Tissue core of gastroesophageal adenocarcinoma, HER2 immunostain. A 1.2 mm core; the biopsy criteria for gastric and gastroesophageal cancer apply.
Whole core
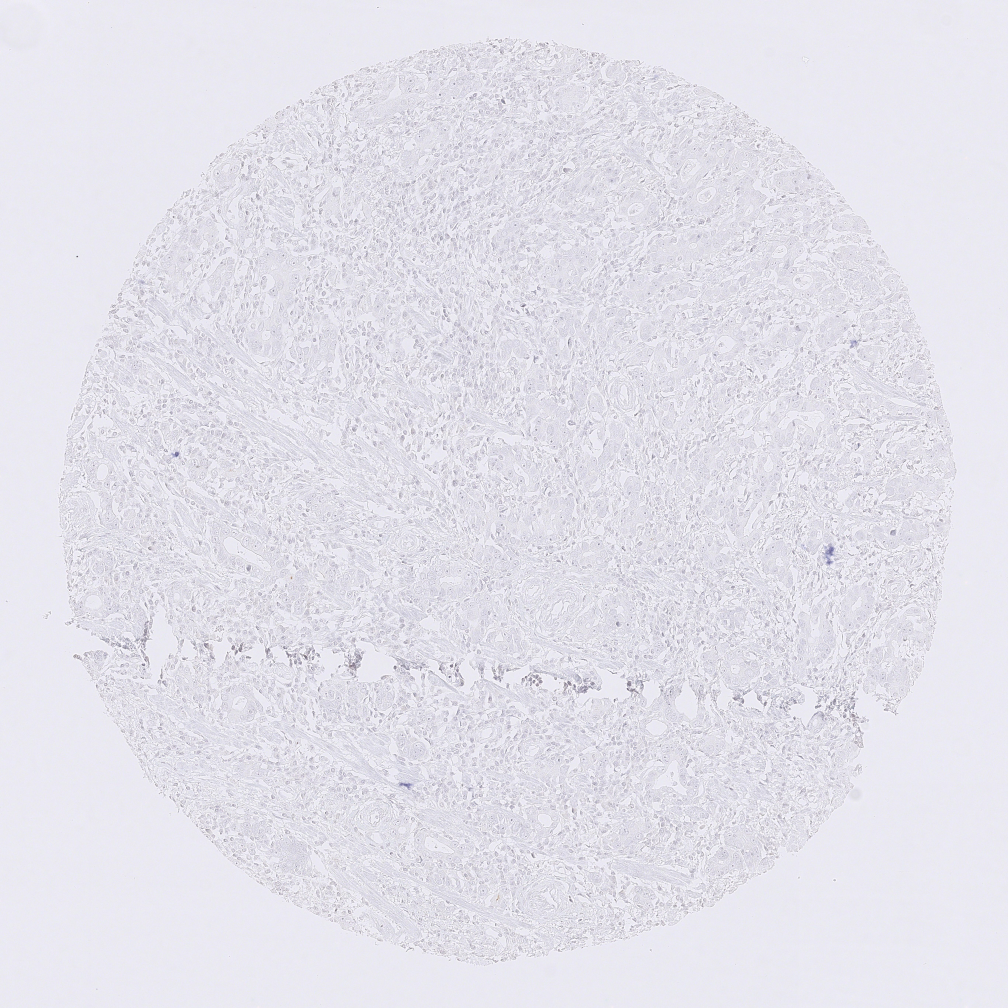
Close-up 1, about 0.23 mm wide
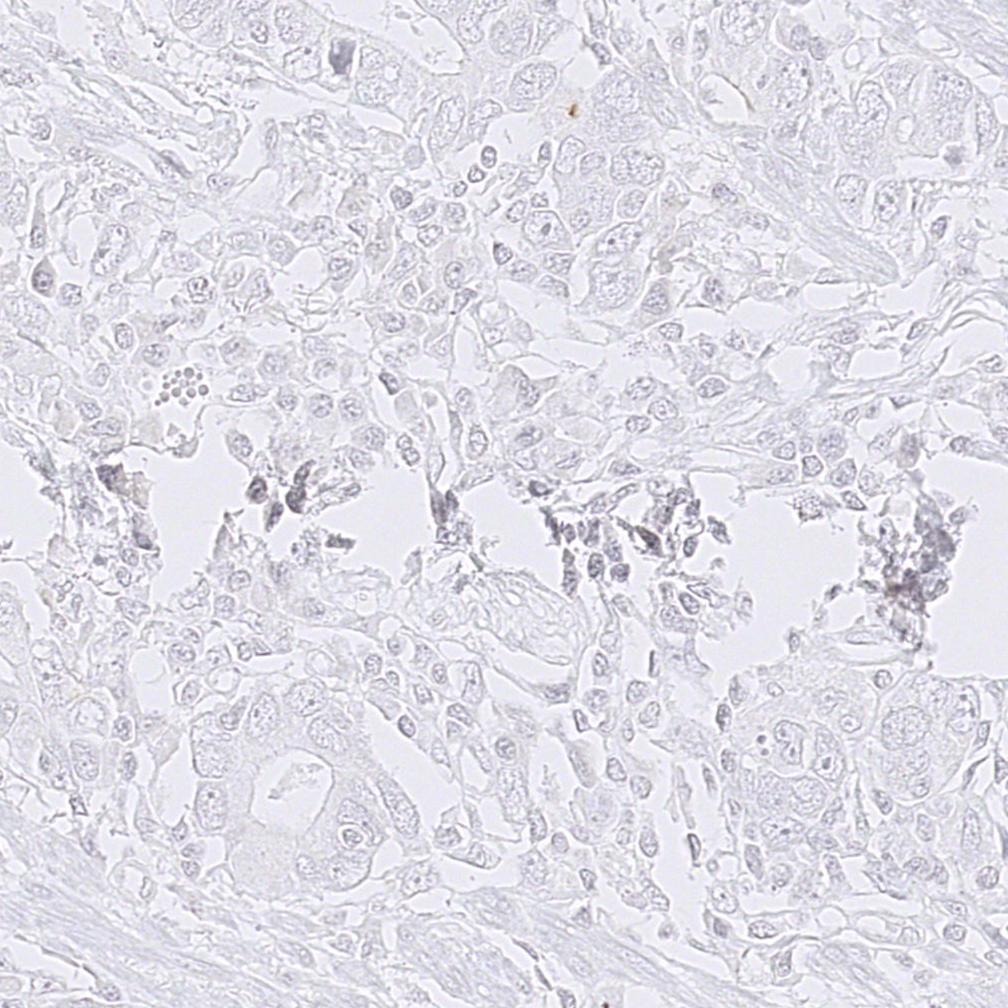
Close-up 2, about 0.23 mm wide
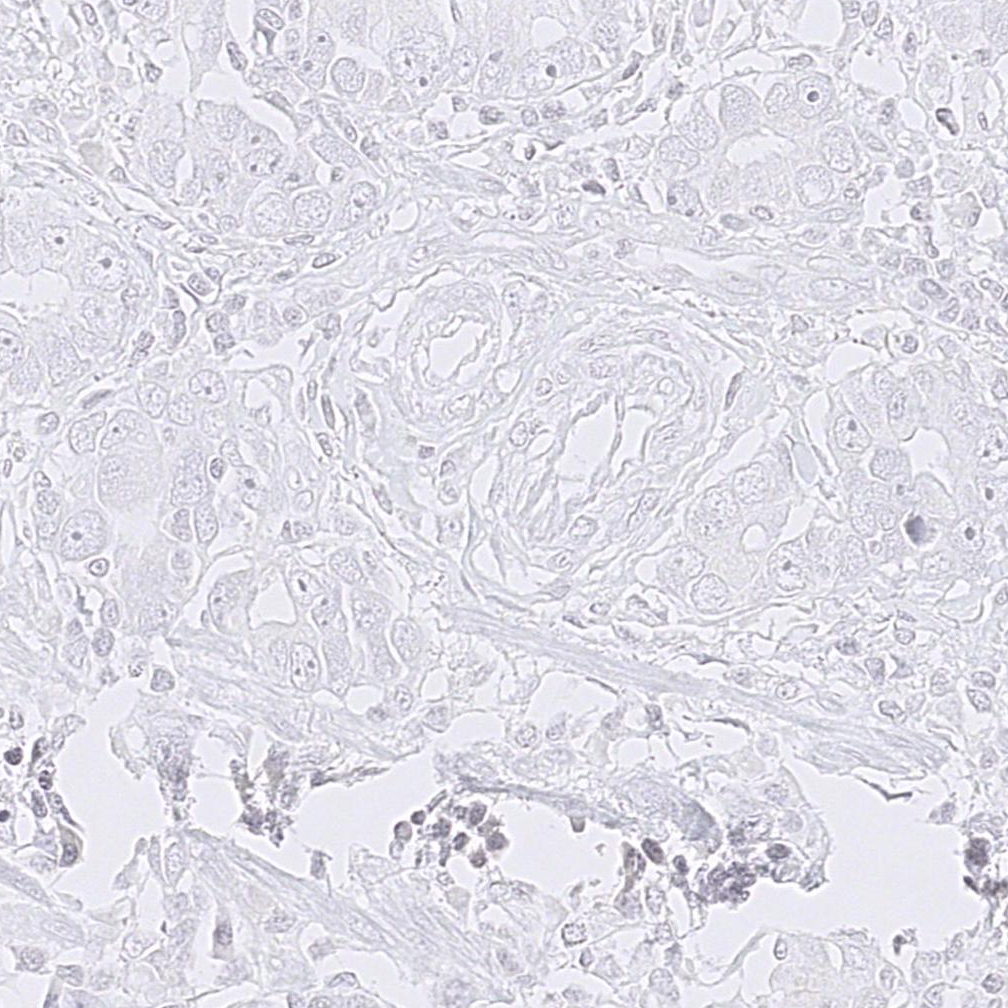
{"her2_score": "0", "interpretation": "negative"}